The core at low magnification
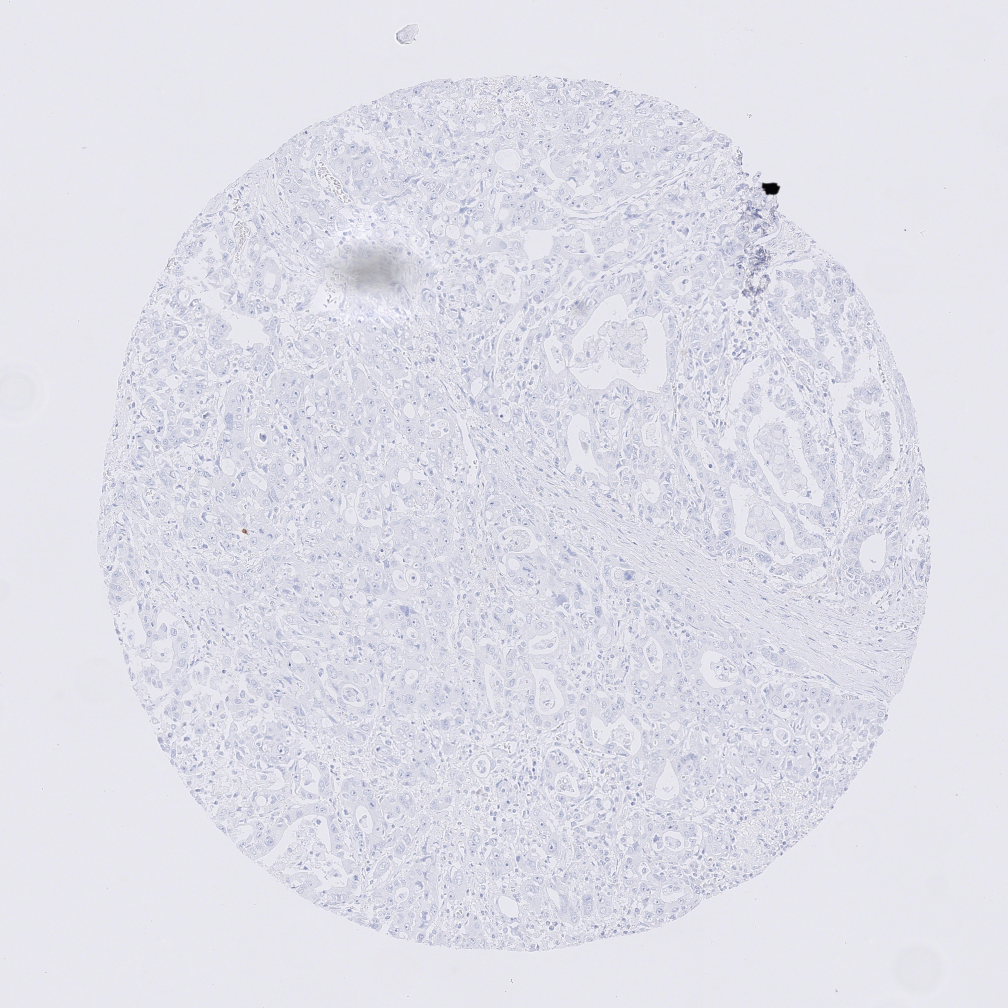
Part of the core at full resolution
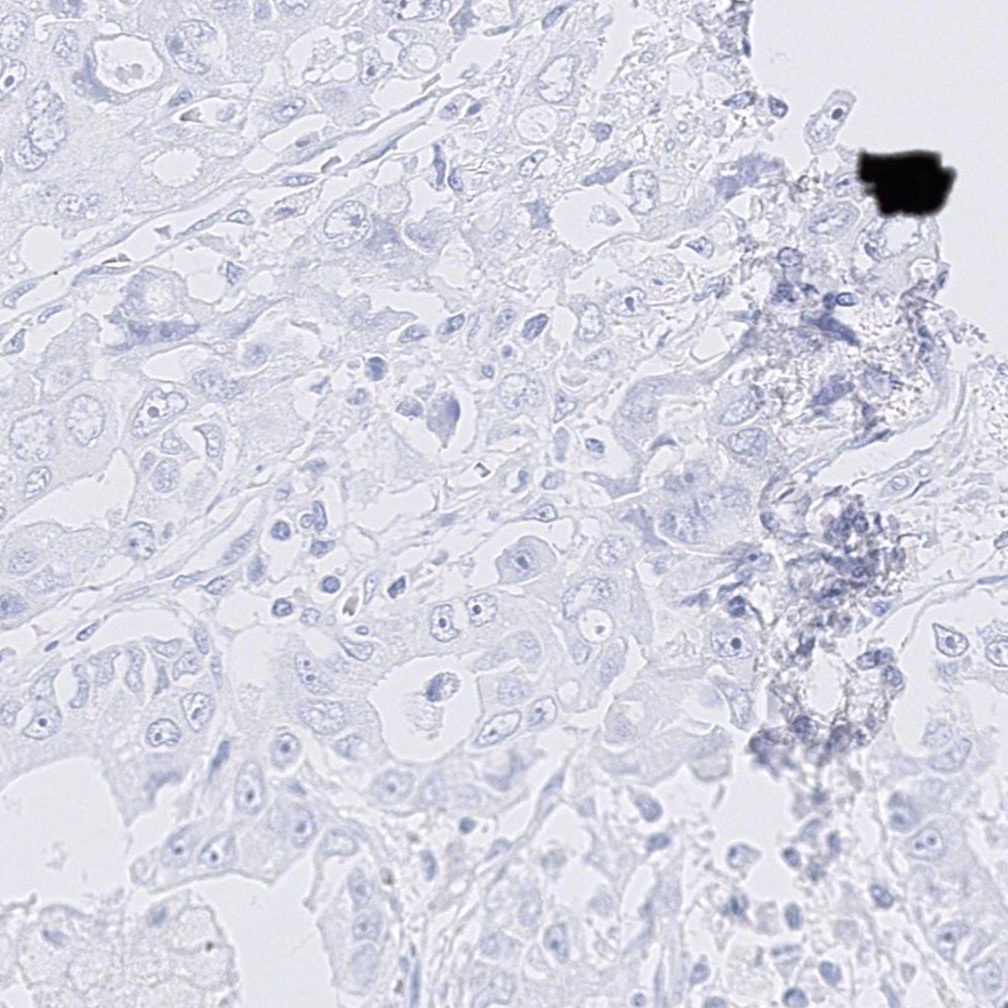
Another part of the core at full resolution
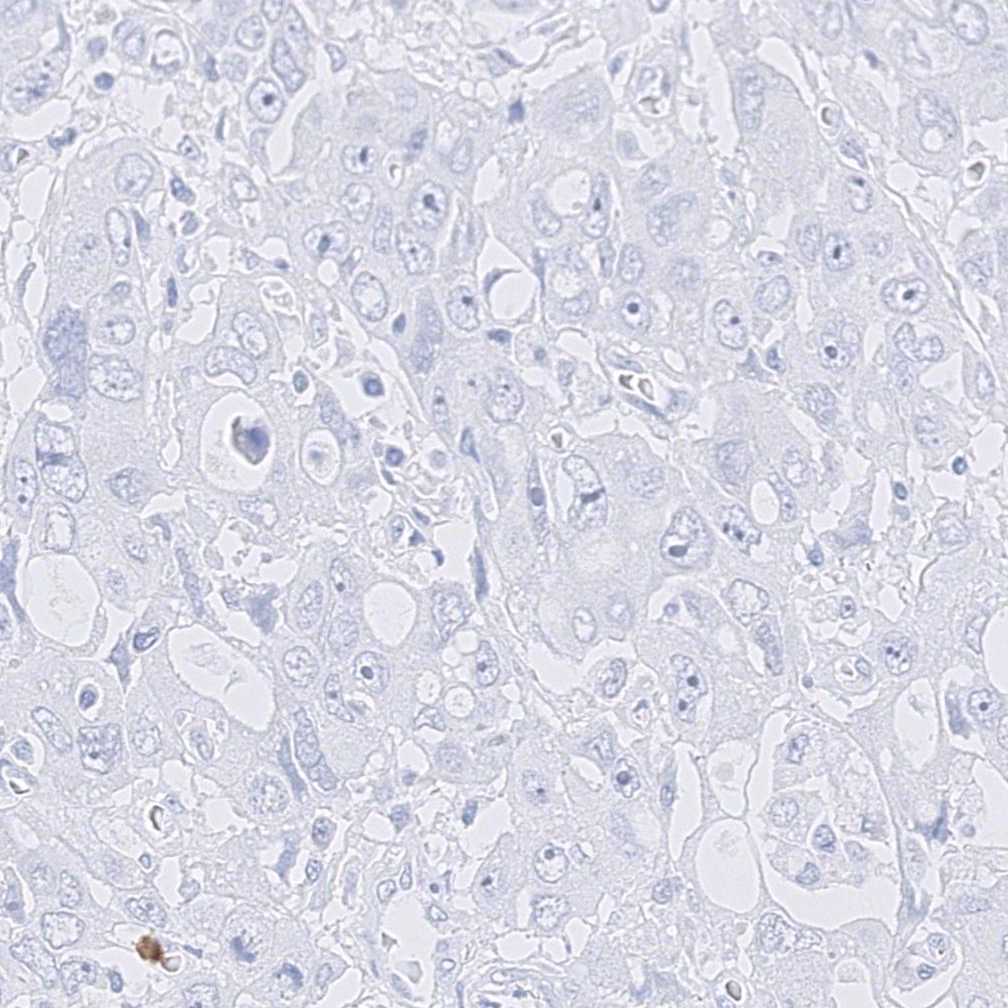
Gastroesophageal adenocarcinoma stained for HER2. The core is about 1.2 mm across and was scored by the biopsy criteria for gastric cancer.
HER2 IHC score 0, defined as no membrane staining, or staining in fewer than 5 tumor cells. The result is negative.